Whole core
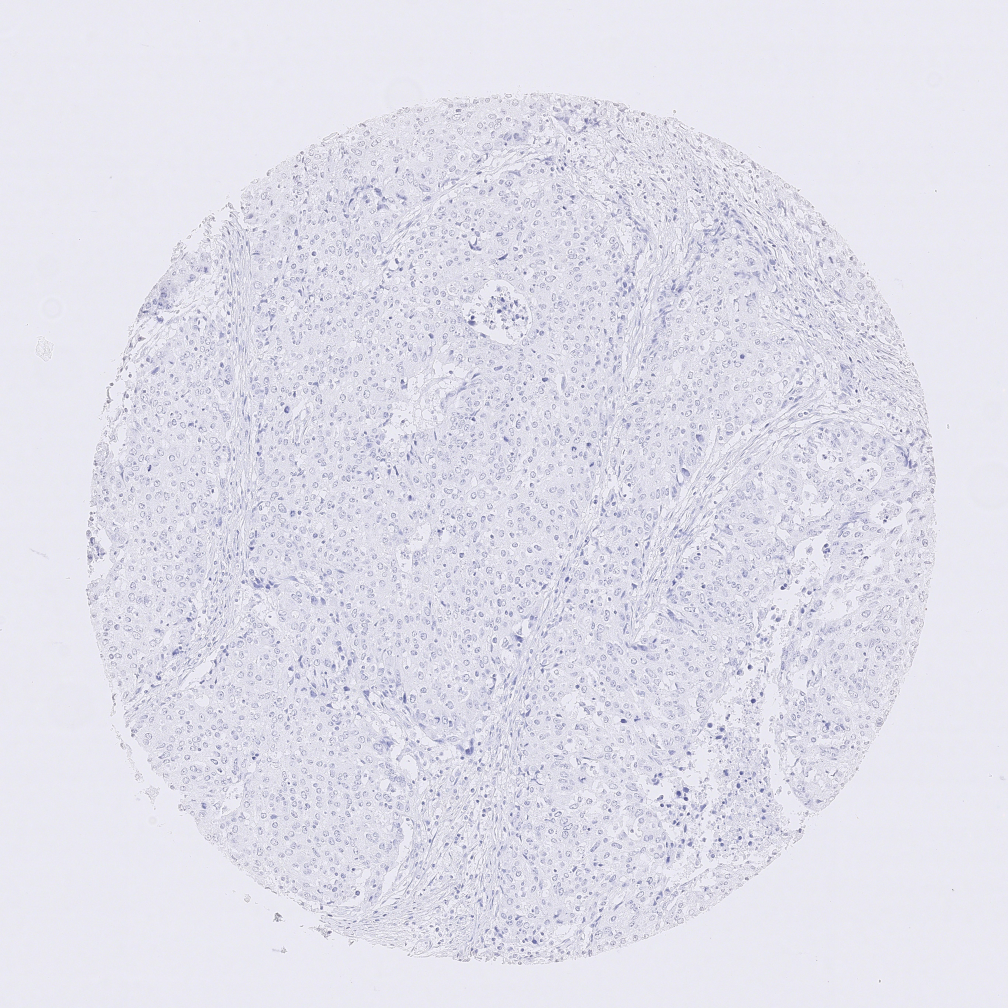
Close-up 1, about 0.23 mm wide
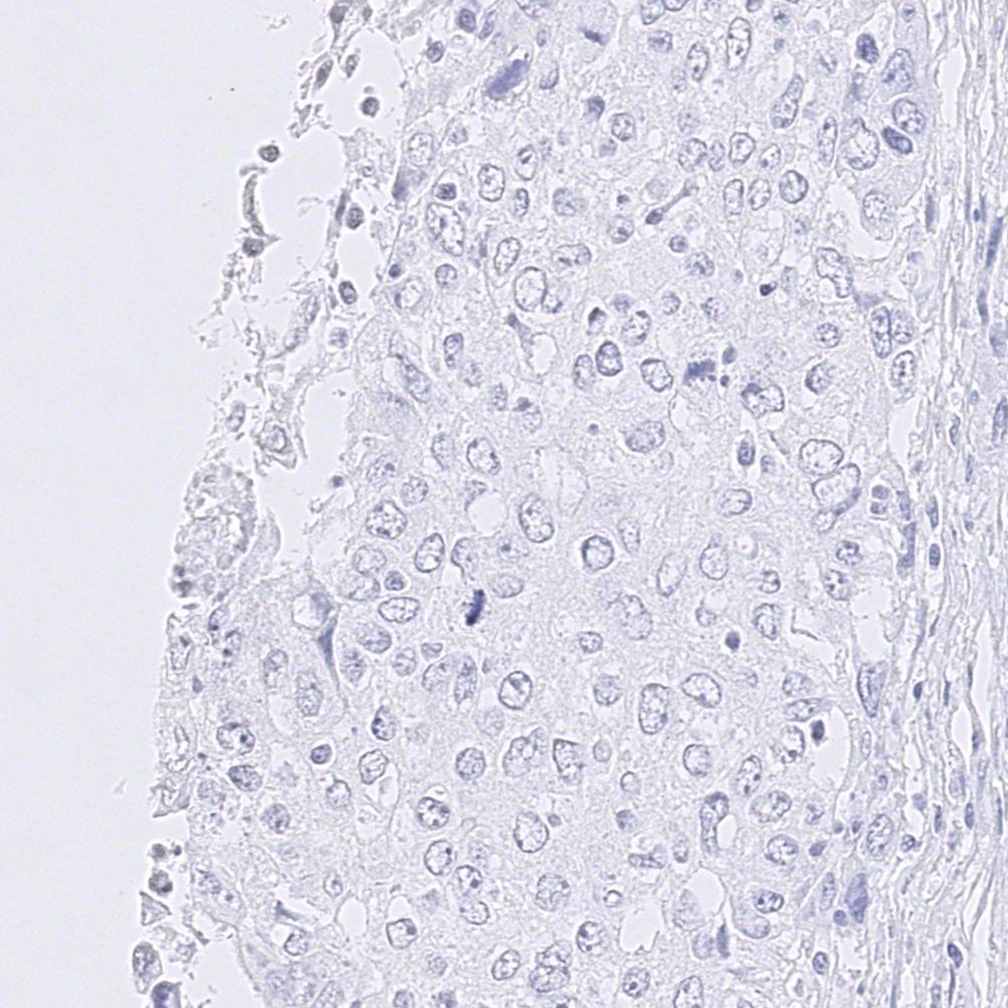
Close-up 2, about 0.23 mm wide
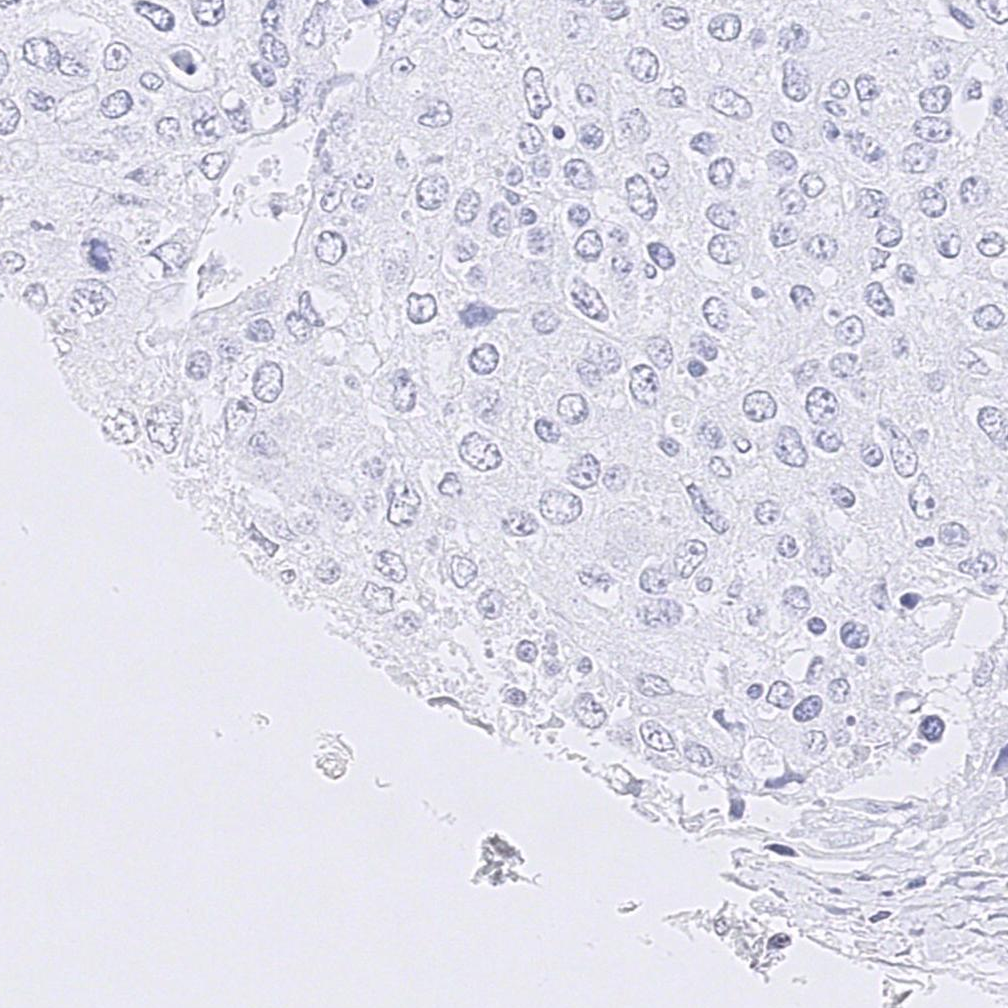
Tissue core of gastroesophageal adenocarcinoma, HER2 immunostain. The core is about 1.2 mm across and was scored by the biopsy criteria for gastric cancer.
IHC score: 0
Interpretation: negative